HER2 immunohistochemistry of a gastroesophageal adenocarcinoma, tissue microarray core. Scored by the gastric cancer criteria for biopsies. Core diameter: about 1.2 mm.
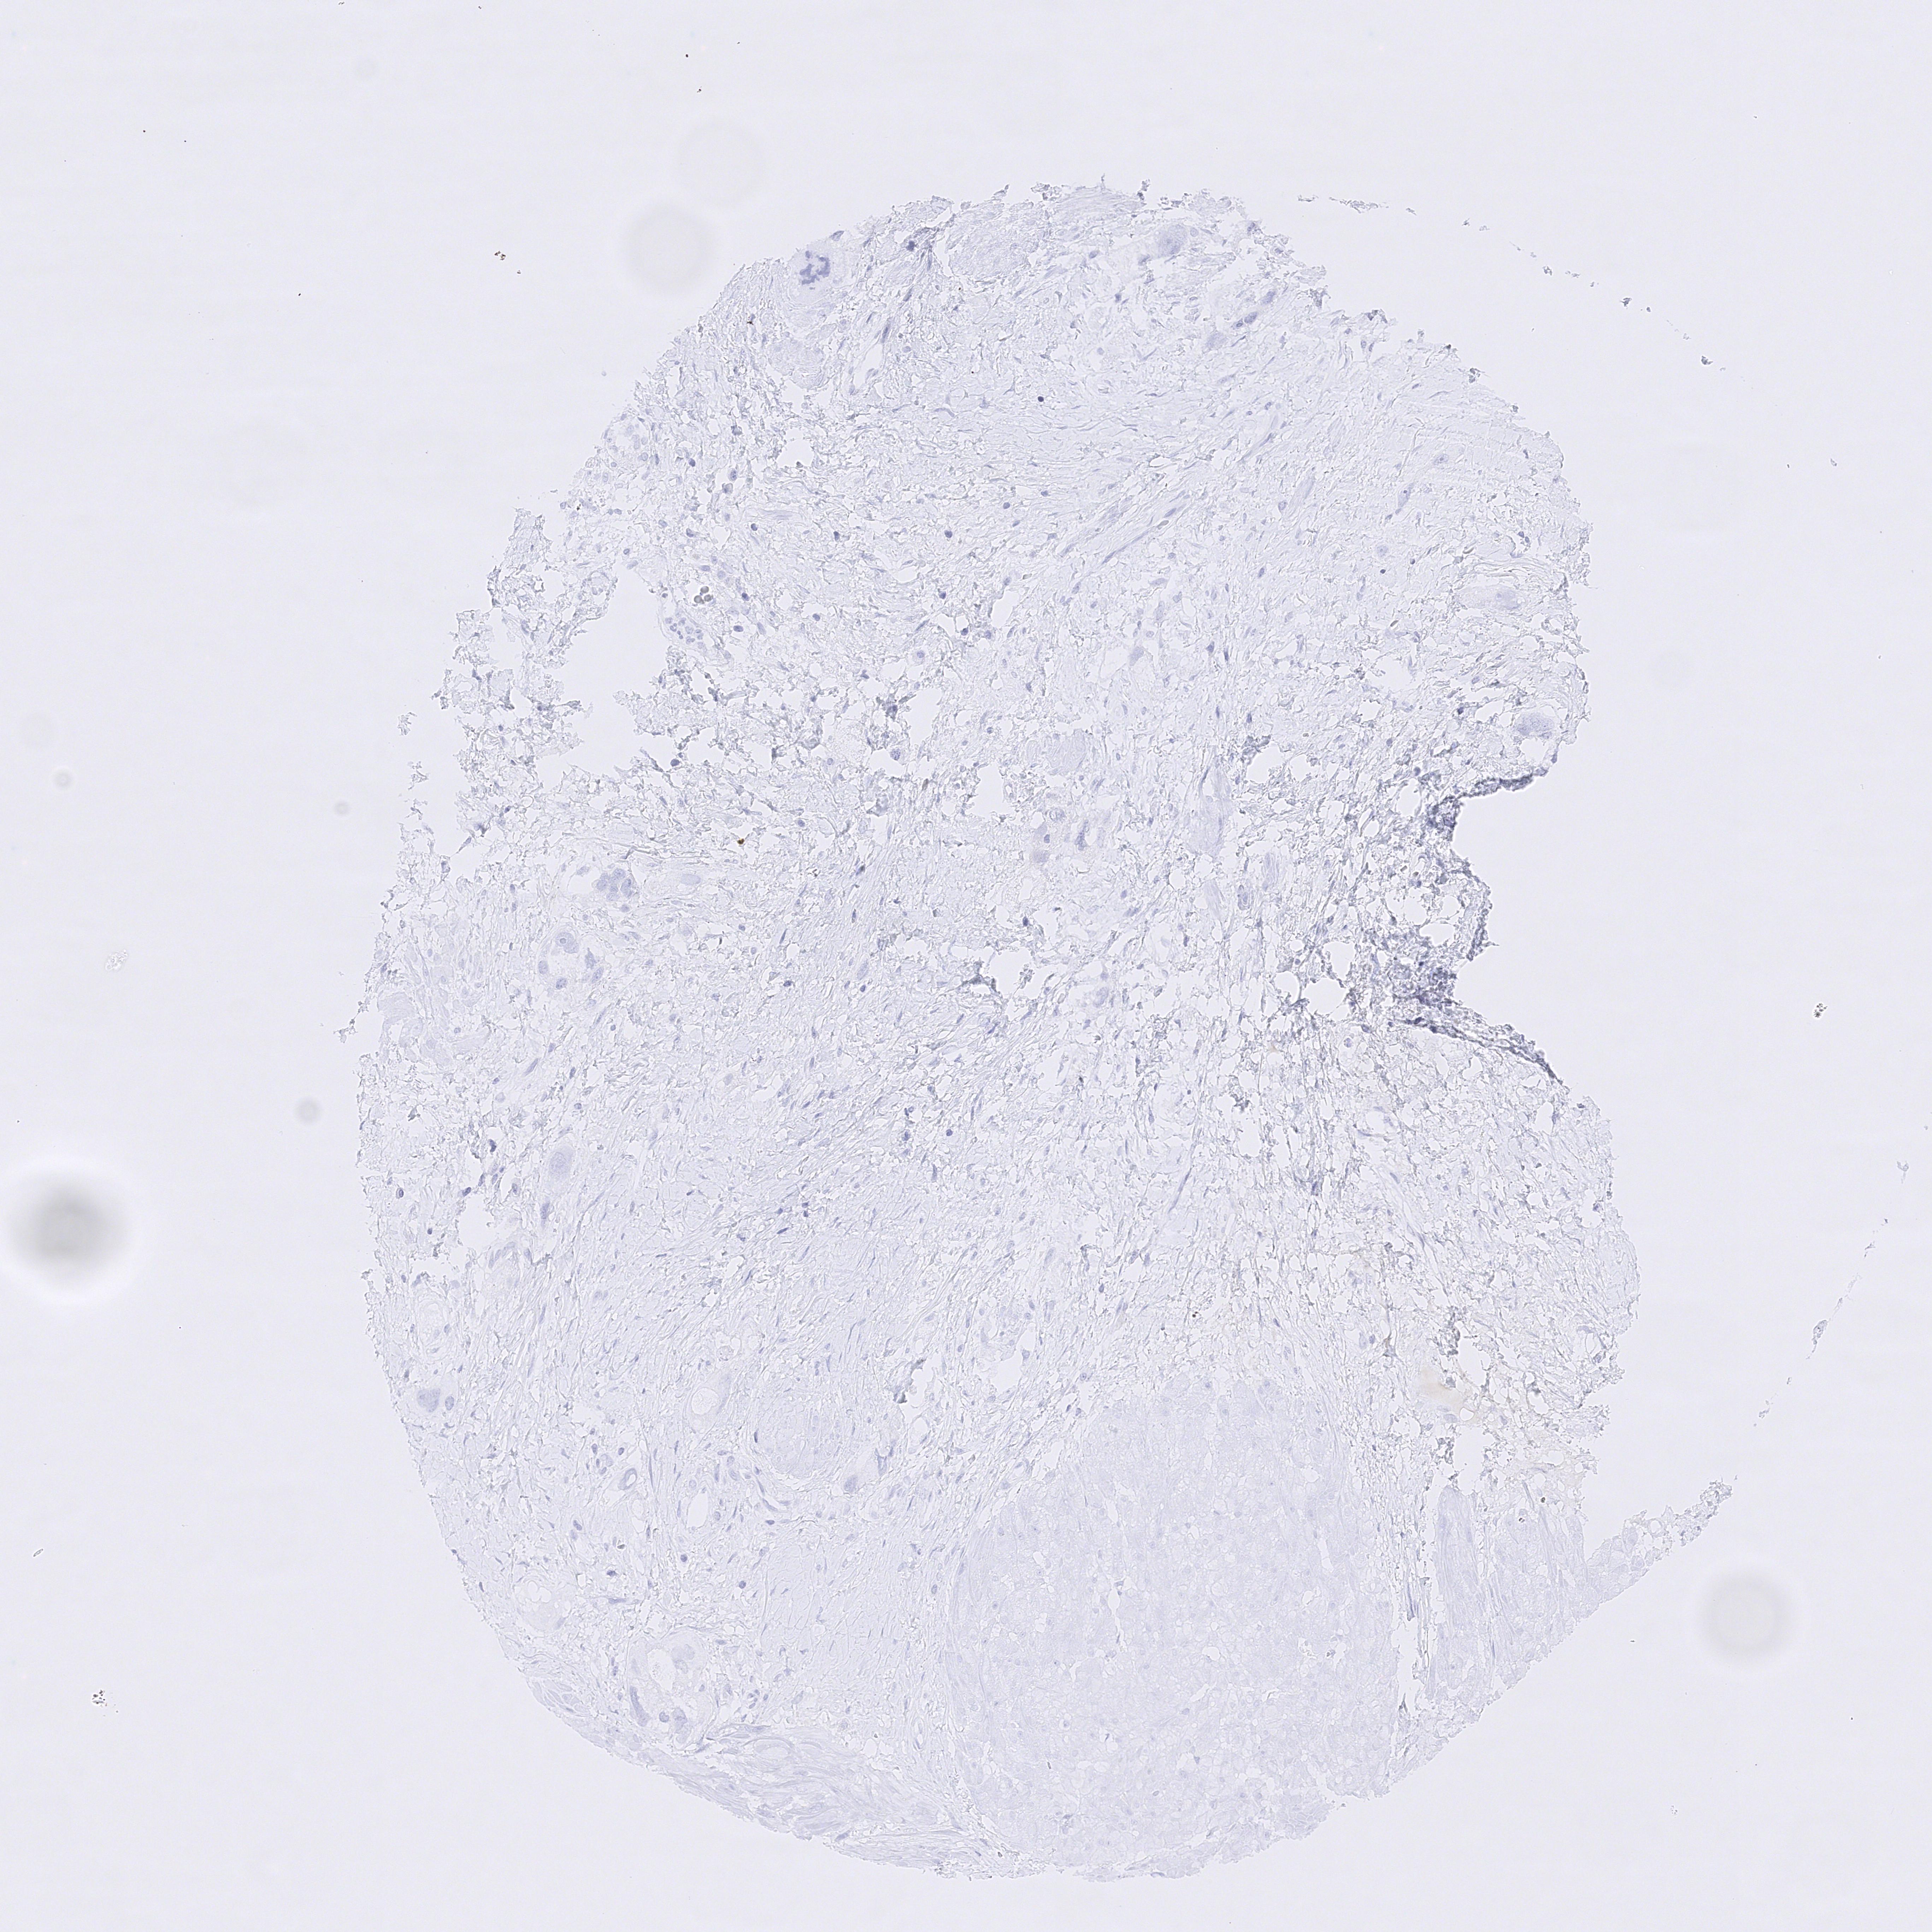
HER2 IHC score: 0
Interpretation: negative